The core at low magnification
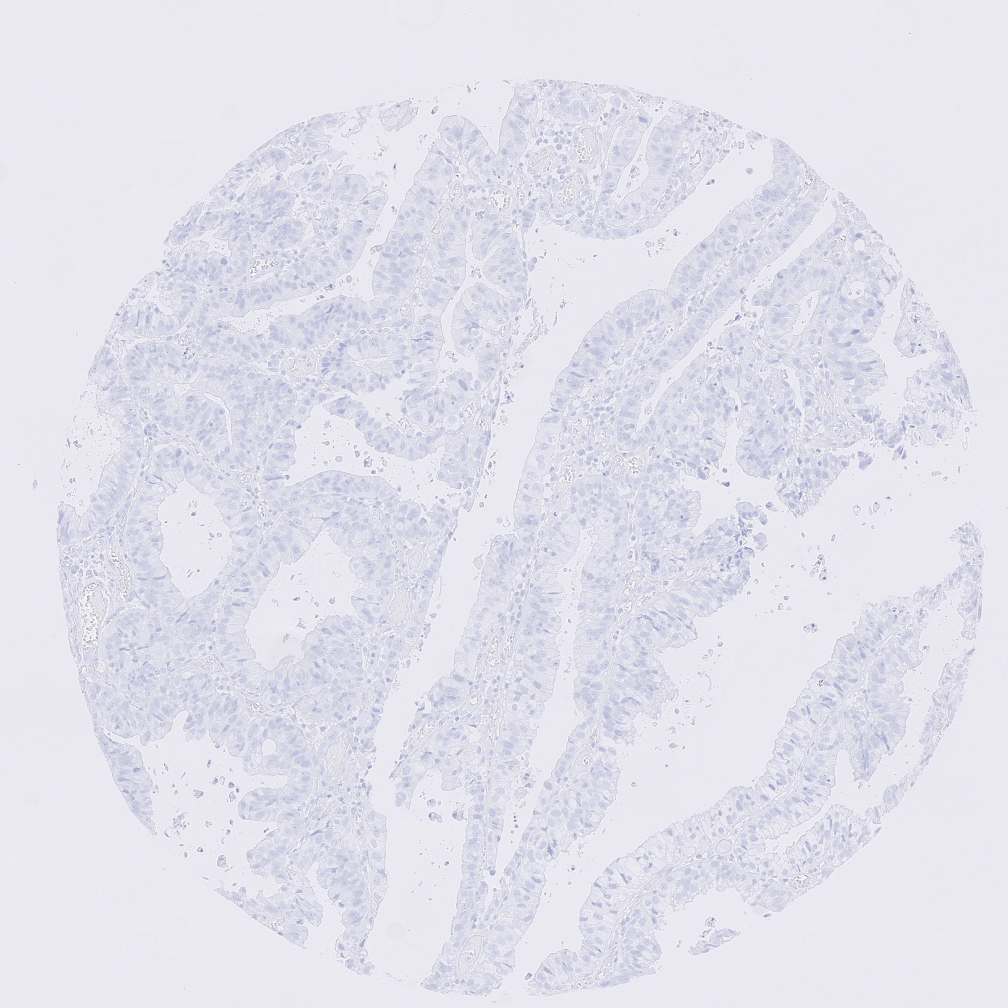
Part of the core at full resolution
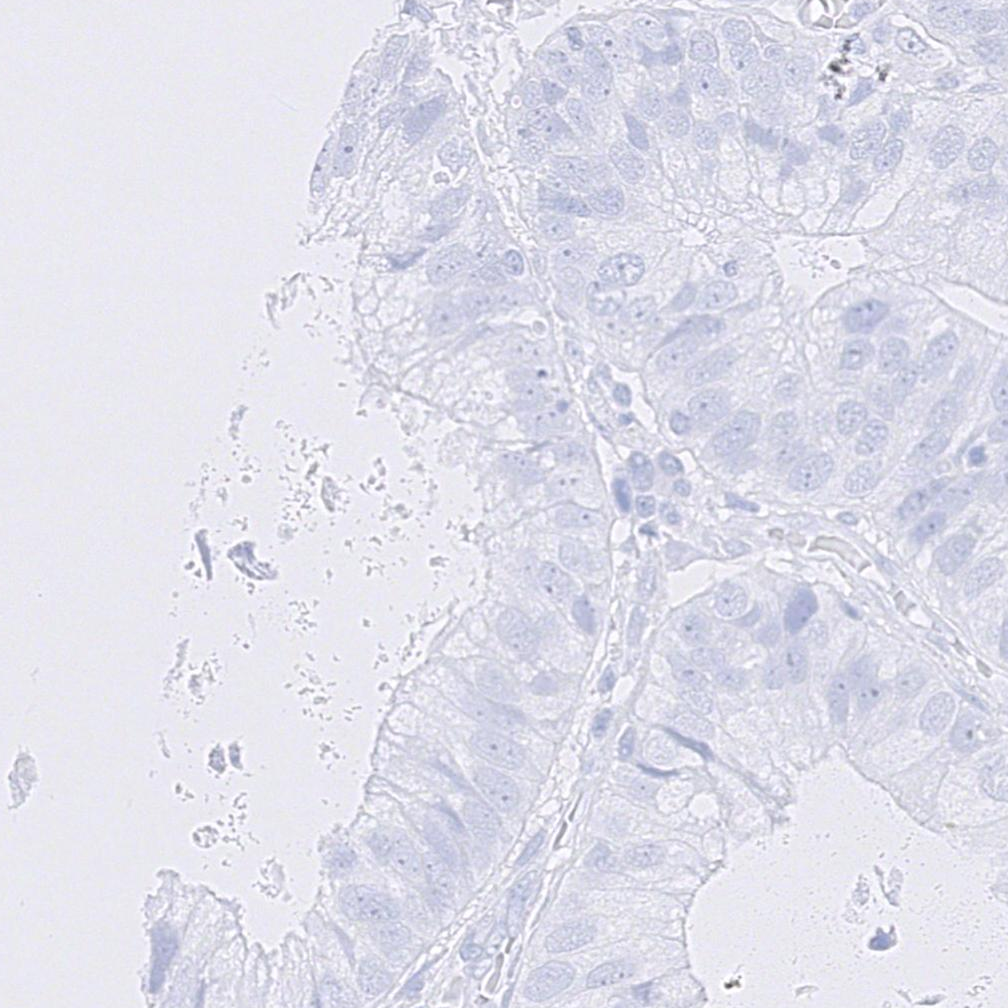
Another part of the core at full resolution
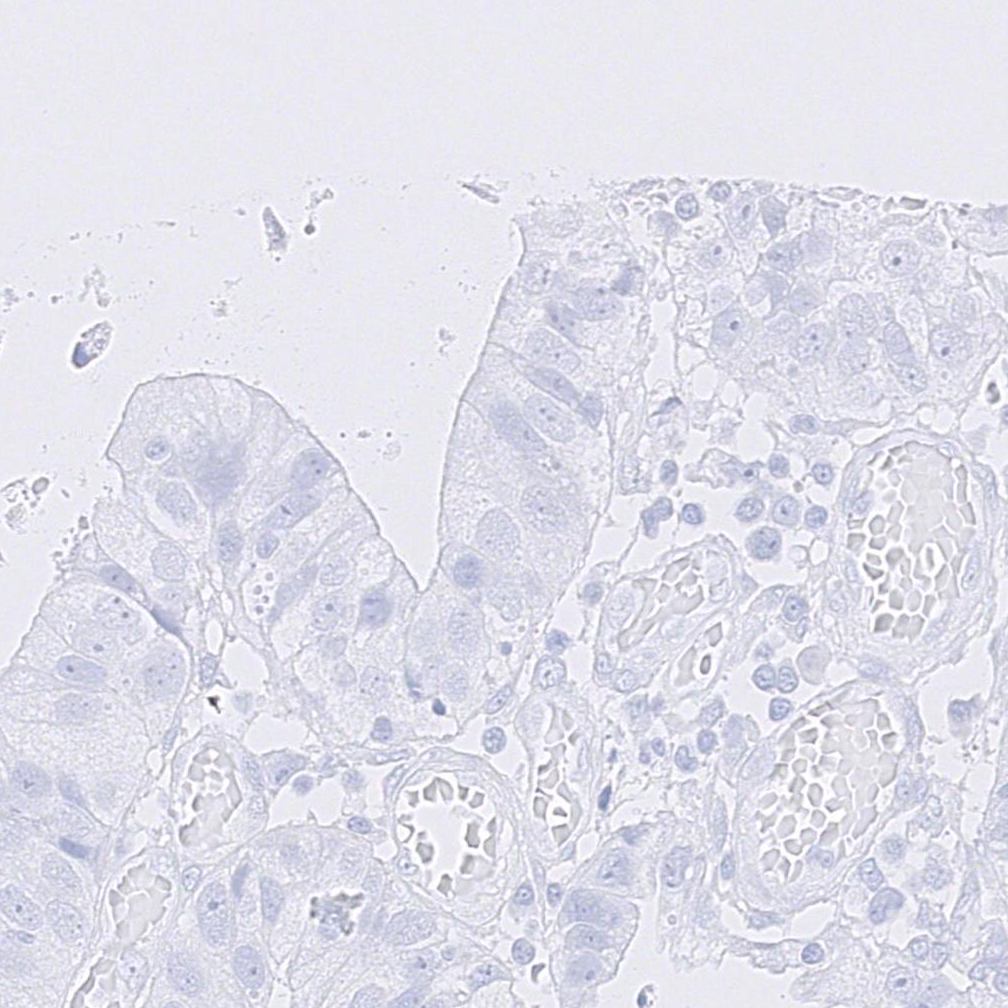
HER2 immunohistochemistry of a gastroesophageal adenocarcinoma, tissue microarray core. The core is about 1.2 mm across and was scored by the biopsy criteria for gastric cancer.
HER2 IHC score: 0
Interpretation: negative